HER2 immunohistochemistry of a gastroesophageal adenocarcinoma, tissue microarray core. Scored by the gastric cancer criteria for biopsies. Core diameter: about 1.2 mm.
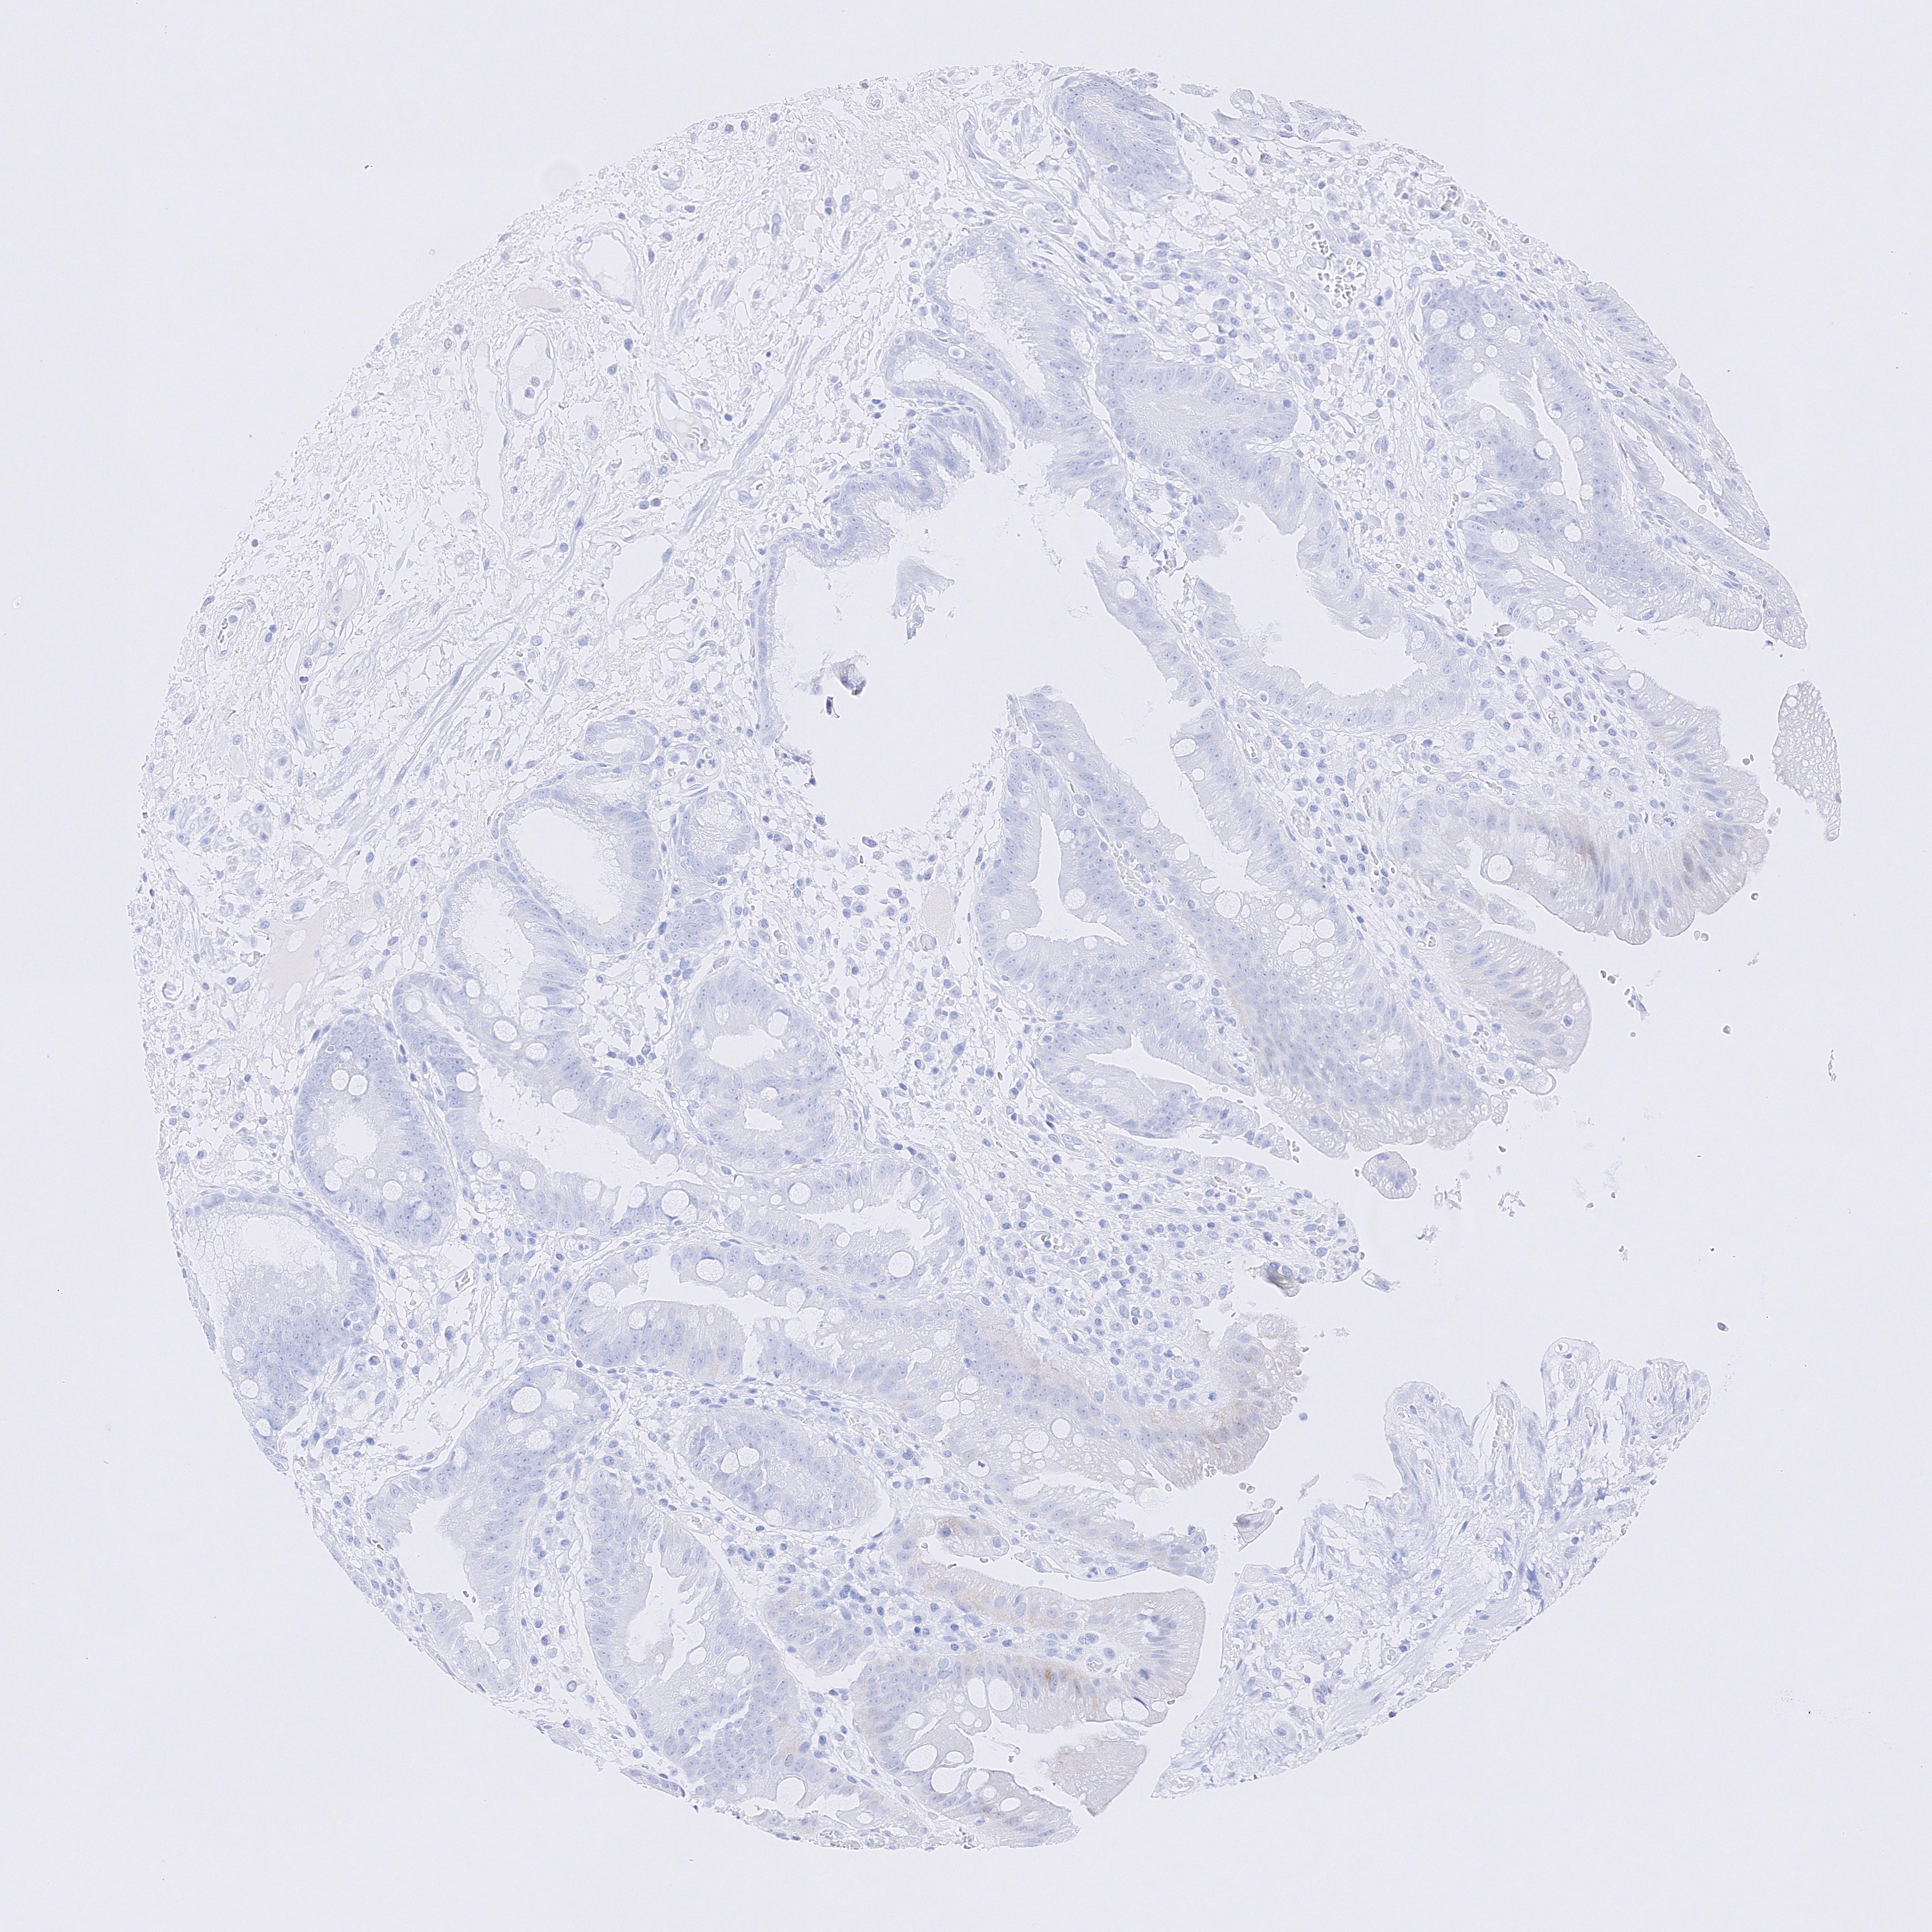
HER2 score: 0
Interpretation: negative